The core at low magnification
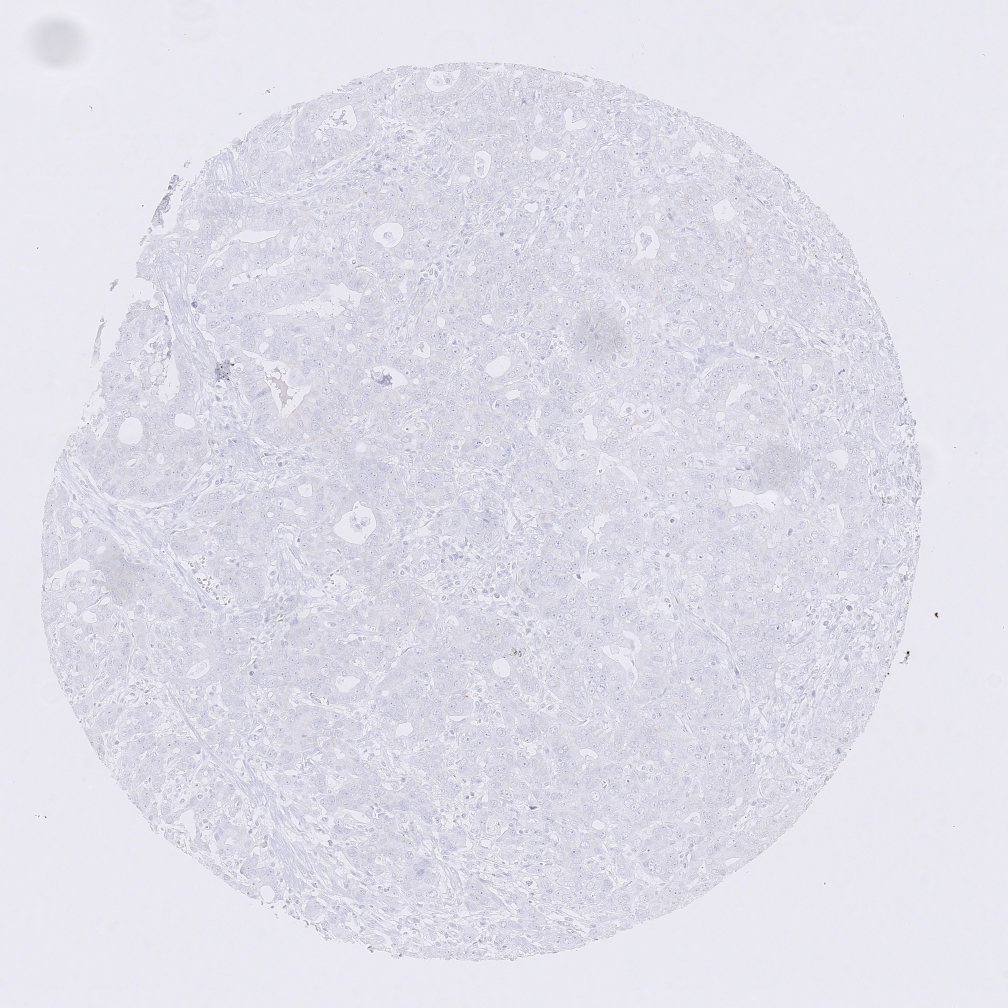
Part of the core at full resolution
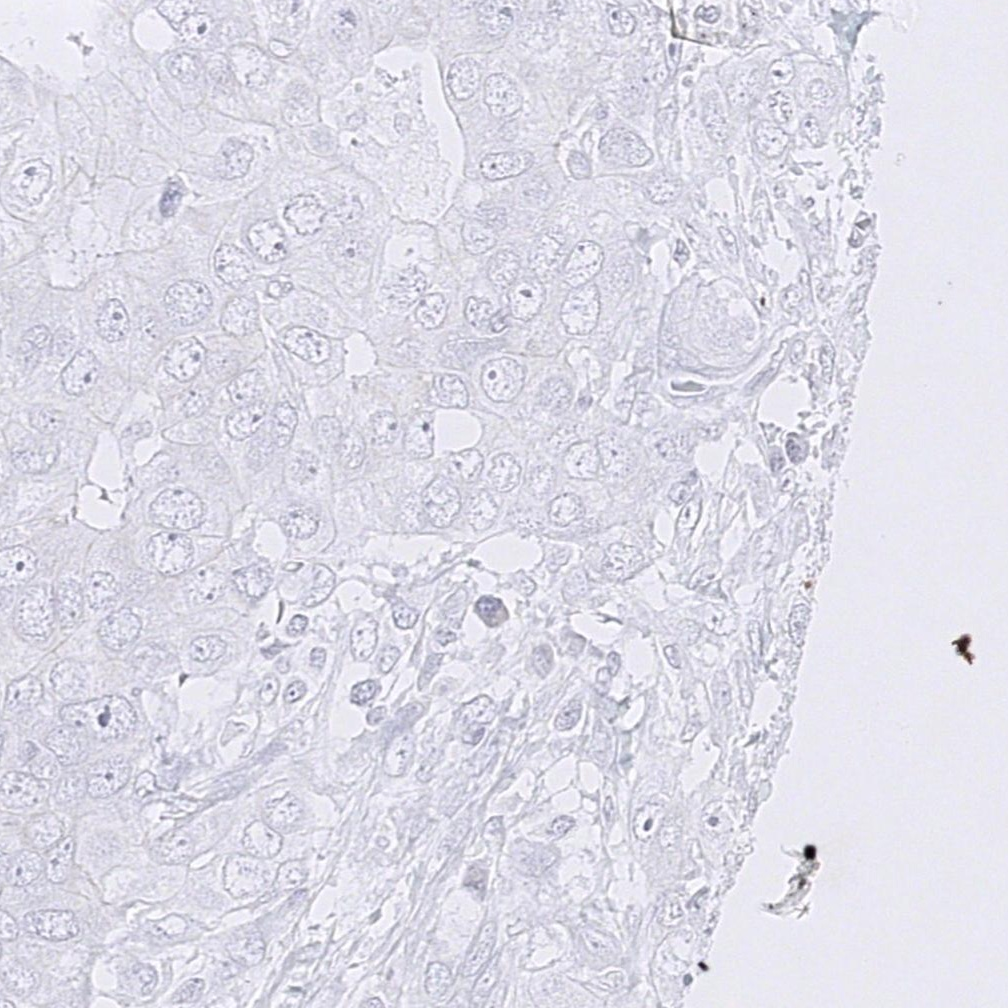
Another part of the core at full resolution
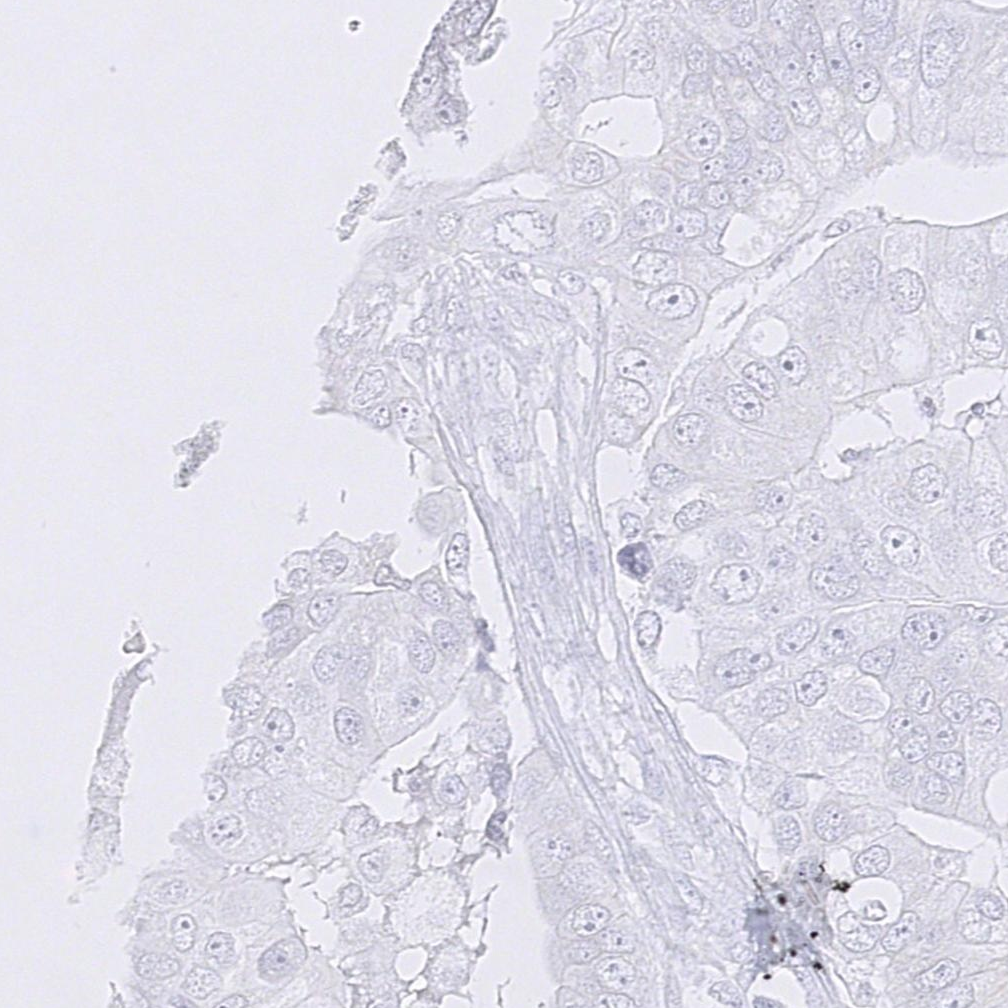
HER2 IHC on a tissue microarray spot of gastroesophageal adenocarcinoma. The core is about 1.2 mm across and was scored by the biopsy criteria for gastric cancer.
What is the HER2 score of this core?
IHC score 0, negative.